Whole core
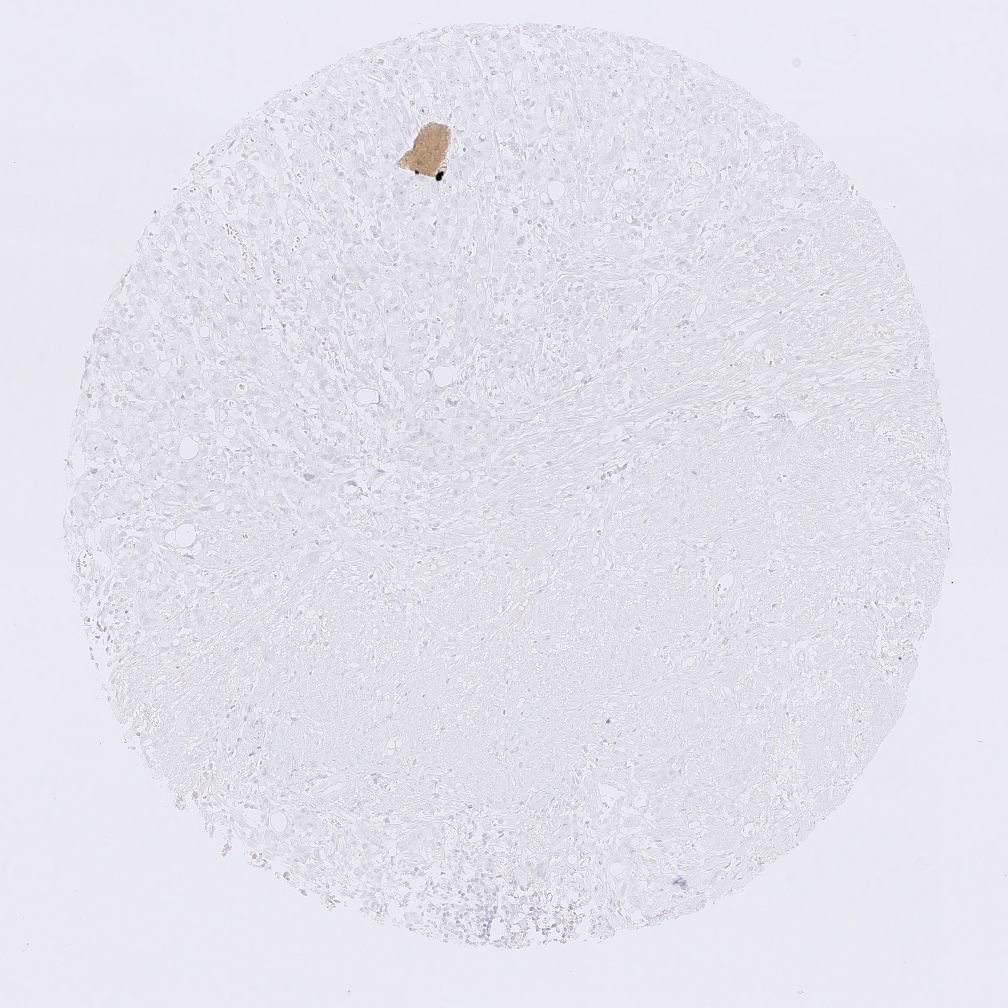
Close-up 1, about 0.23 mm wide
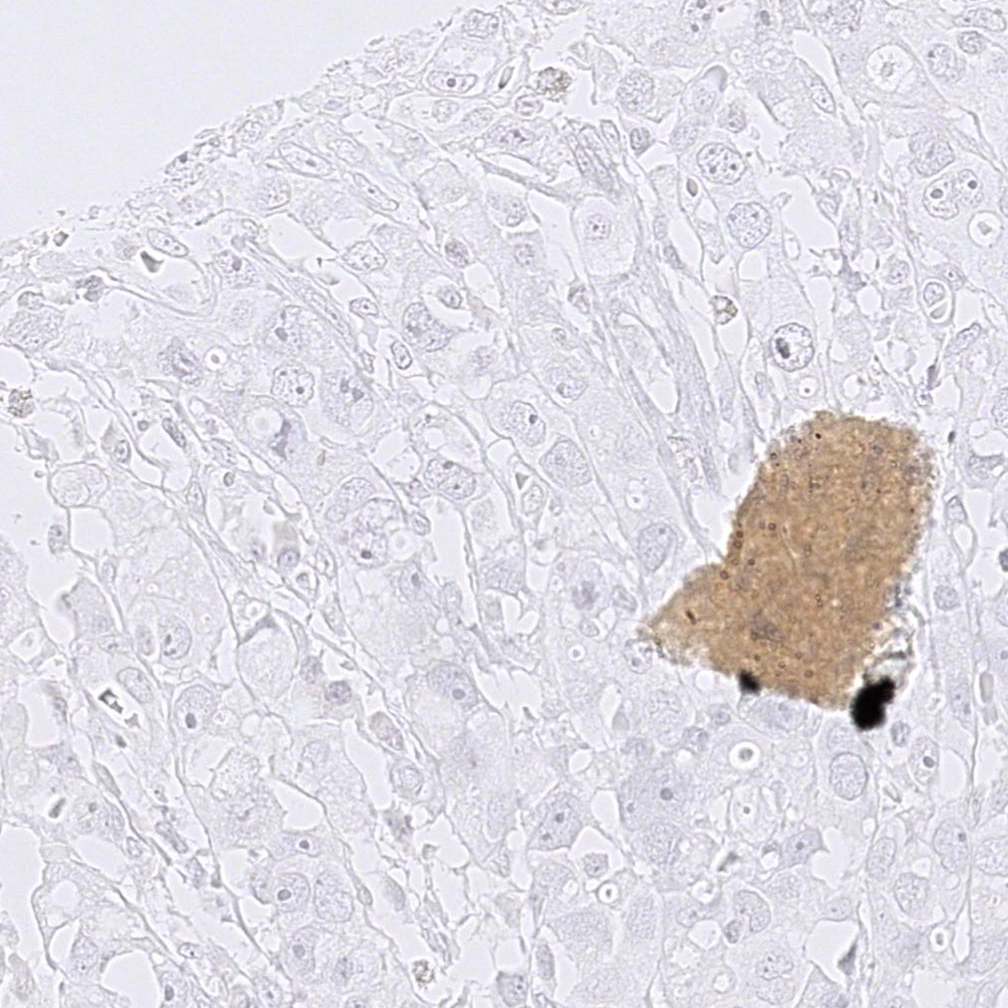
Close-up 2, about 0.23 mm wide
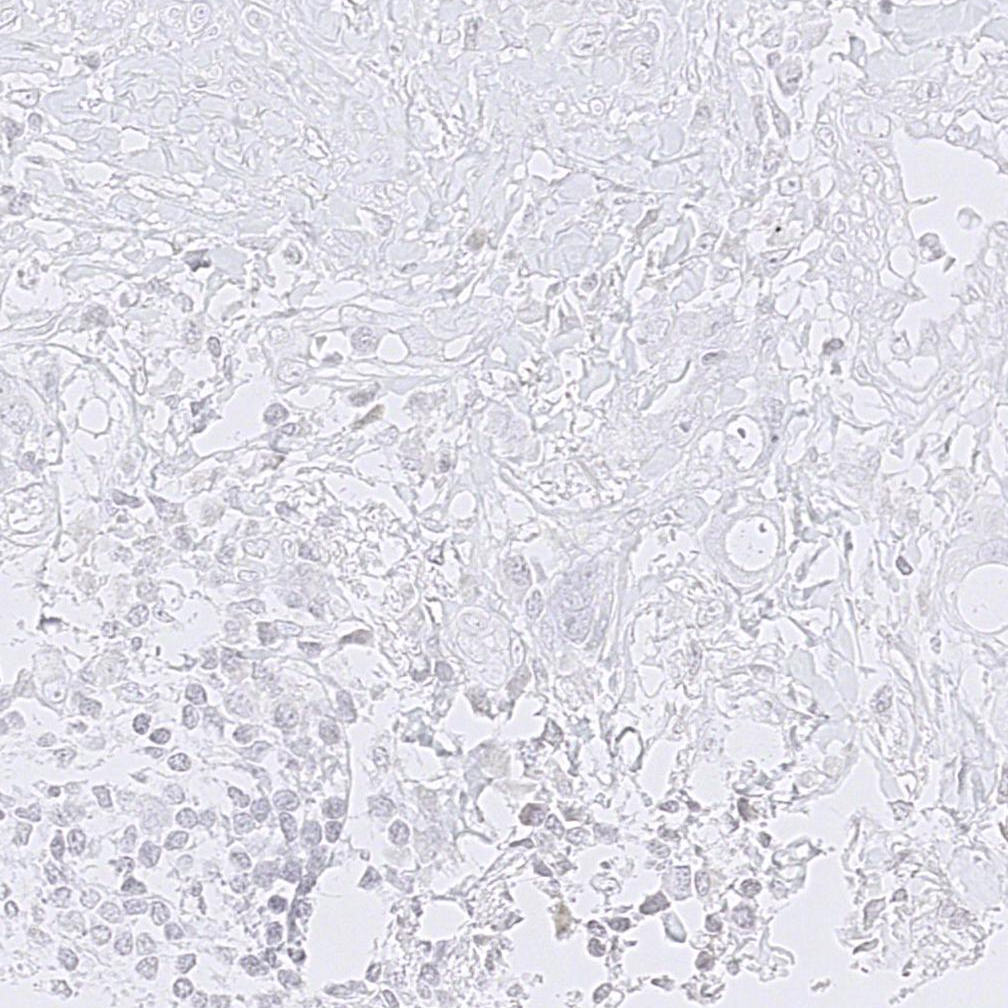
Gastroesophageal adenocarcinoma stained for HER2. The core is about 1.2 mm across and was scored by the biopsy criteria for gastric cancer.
{"her2_ihc_score": "0", "interpretation": "negative"}